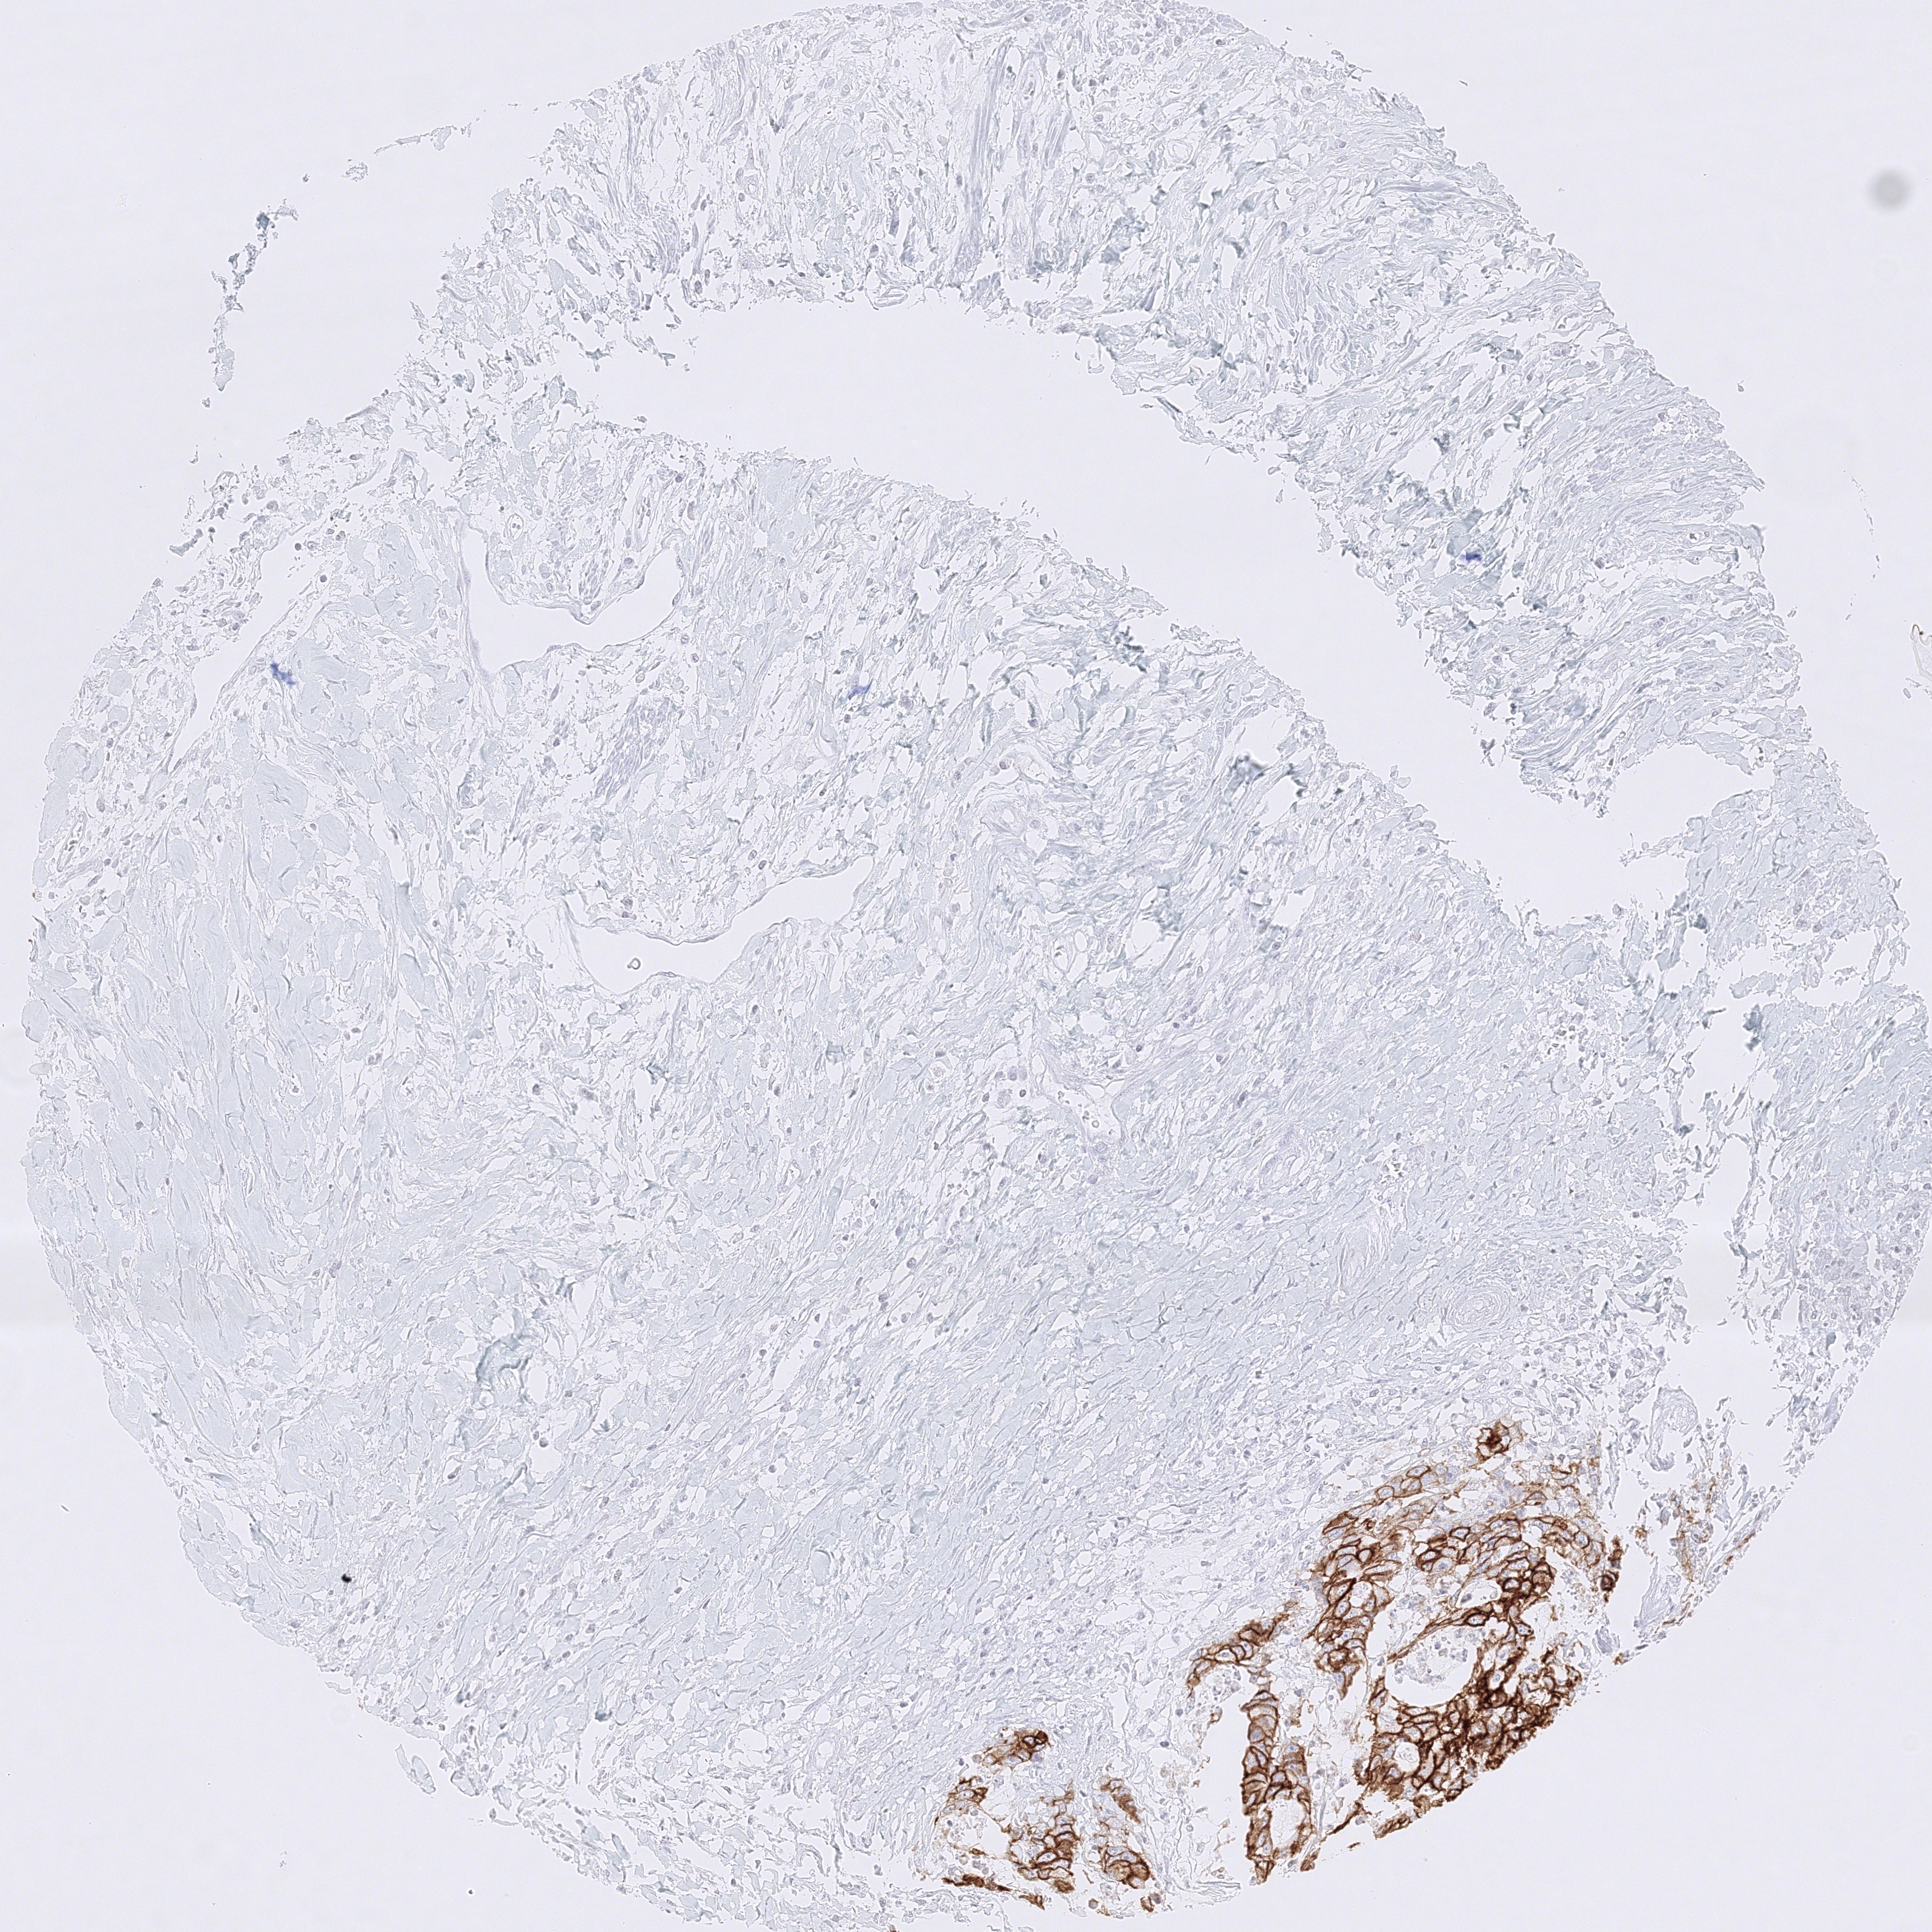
HER2 IHC on a tissue microarray spot of gastroesophageal adenocarcinoma.
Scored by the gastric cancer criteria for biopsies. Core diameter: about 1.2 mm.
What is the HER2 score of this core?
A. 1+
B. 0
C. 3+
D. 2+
C. 3+